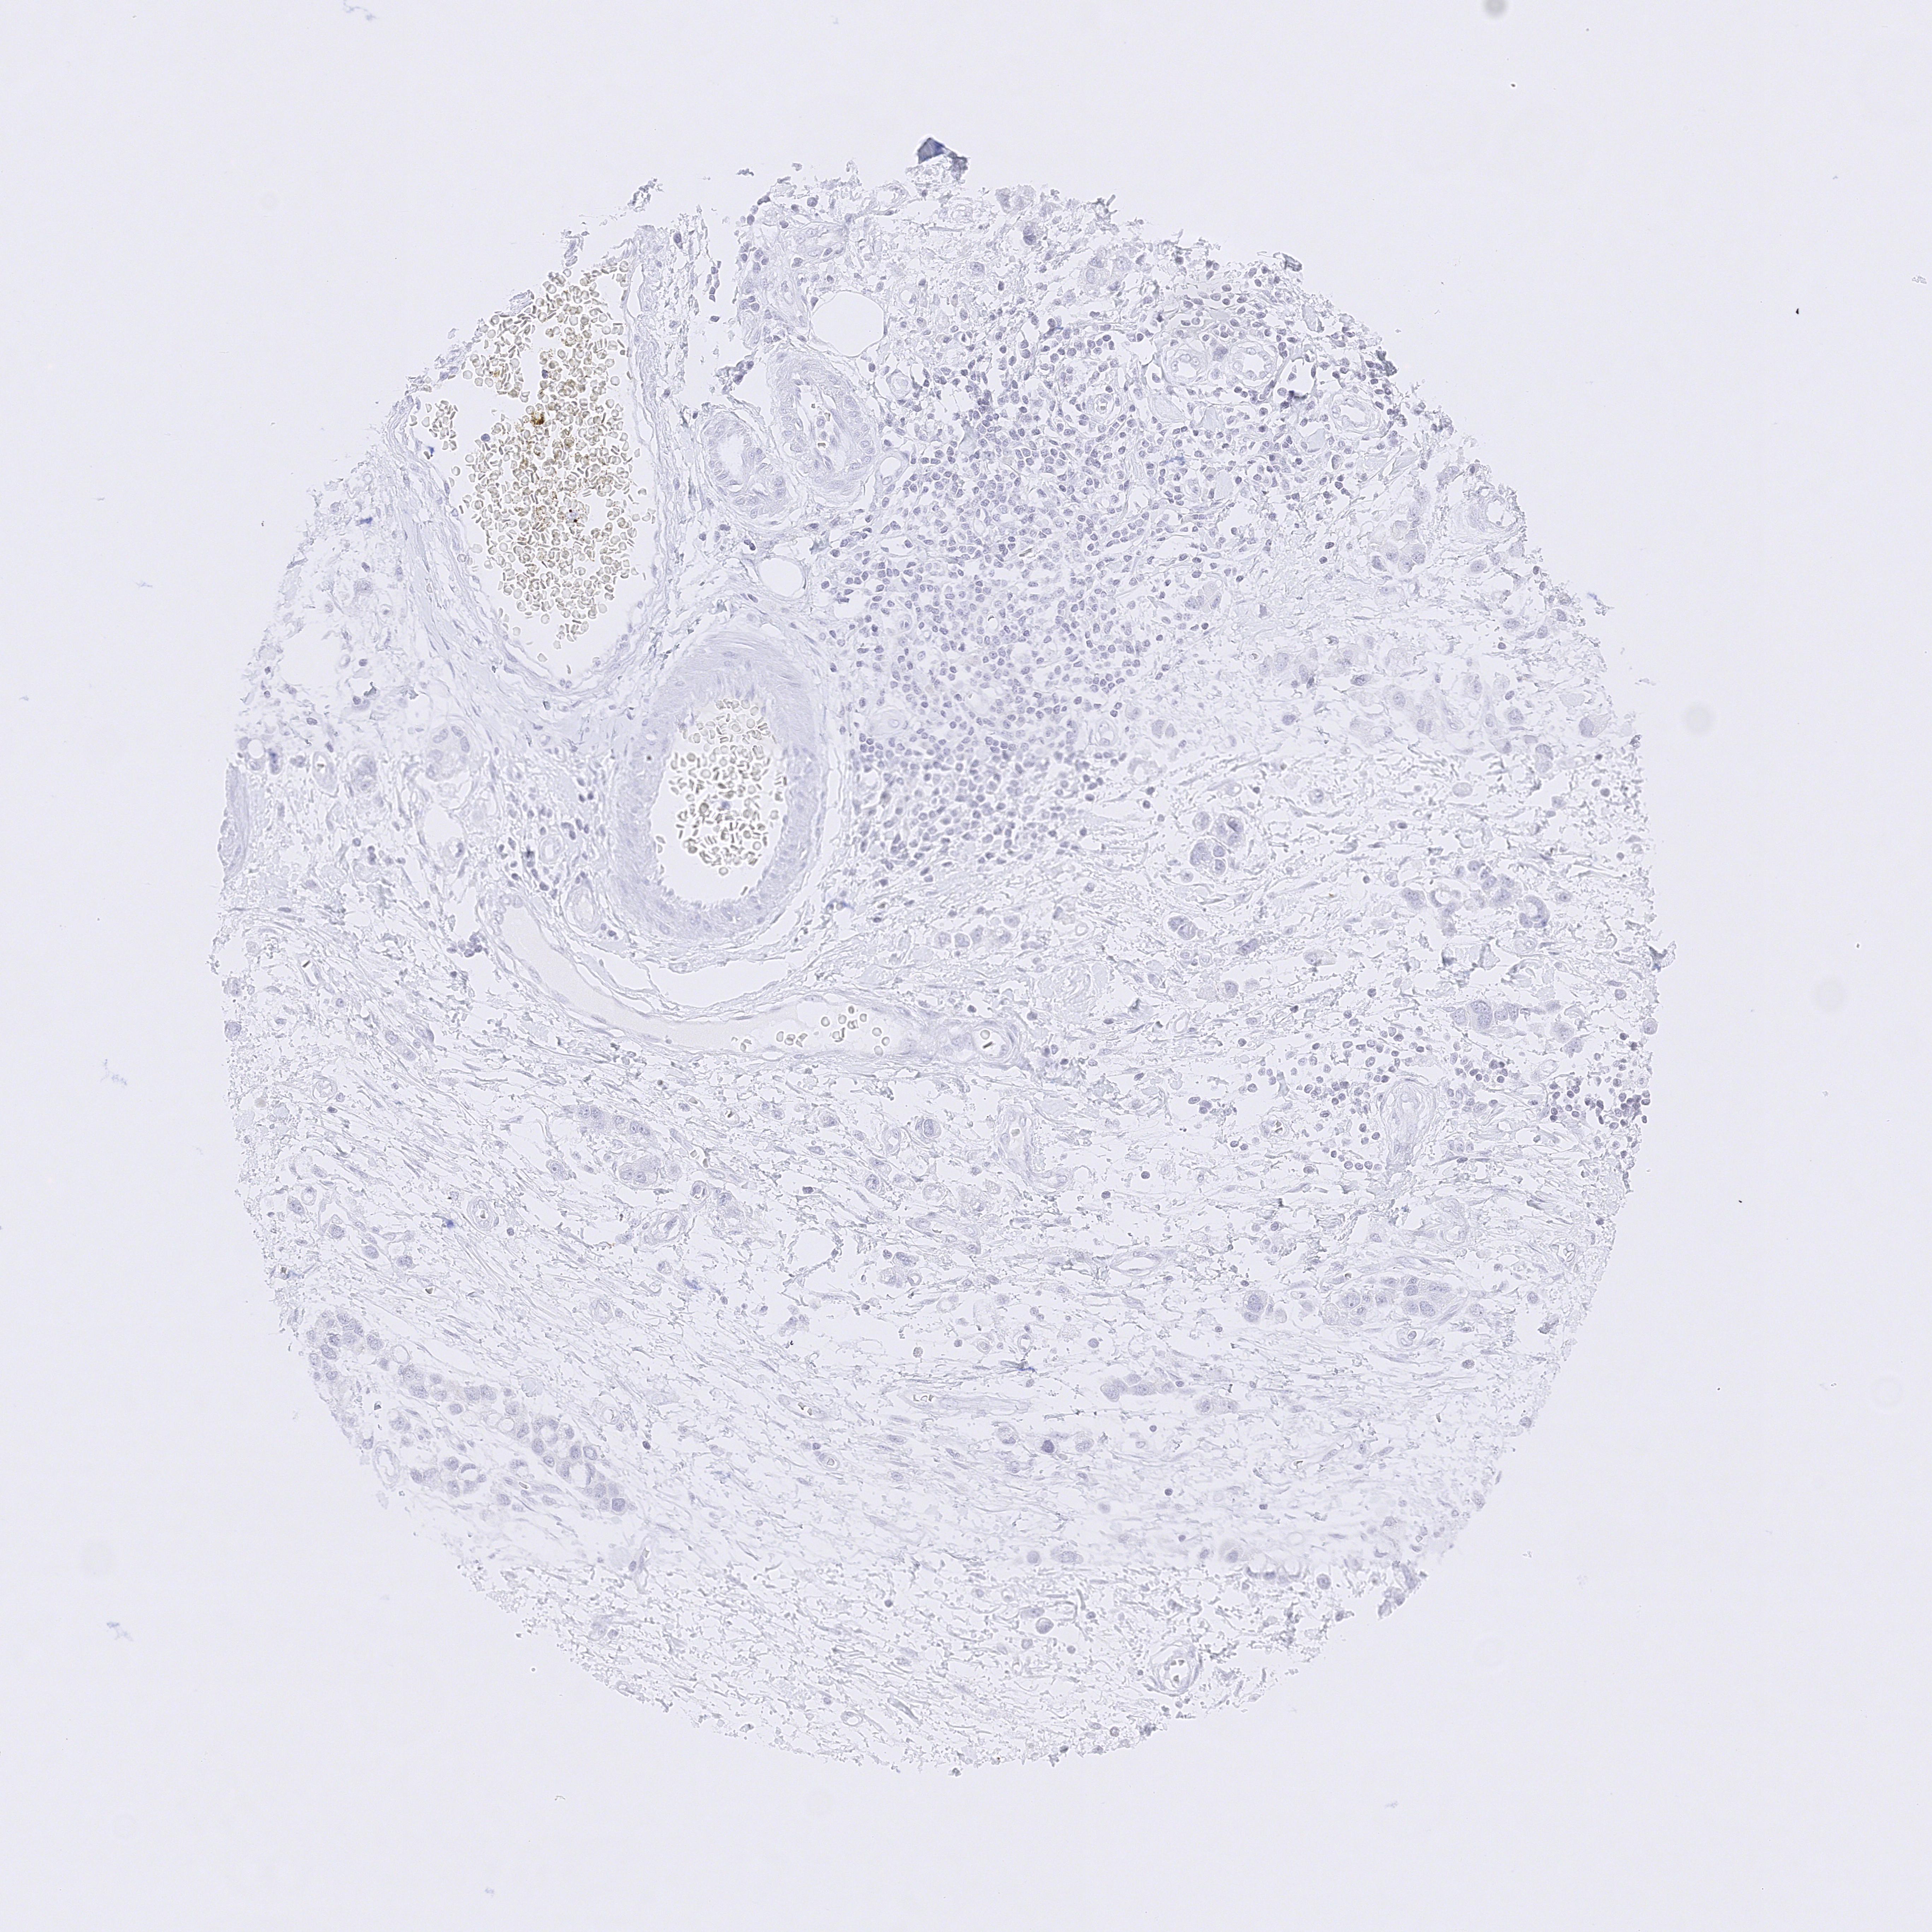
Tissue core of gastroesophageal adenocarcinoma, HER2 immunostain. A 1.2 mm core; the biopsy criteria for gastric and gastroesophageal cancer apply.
Score 0, which is negative.